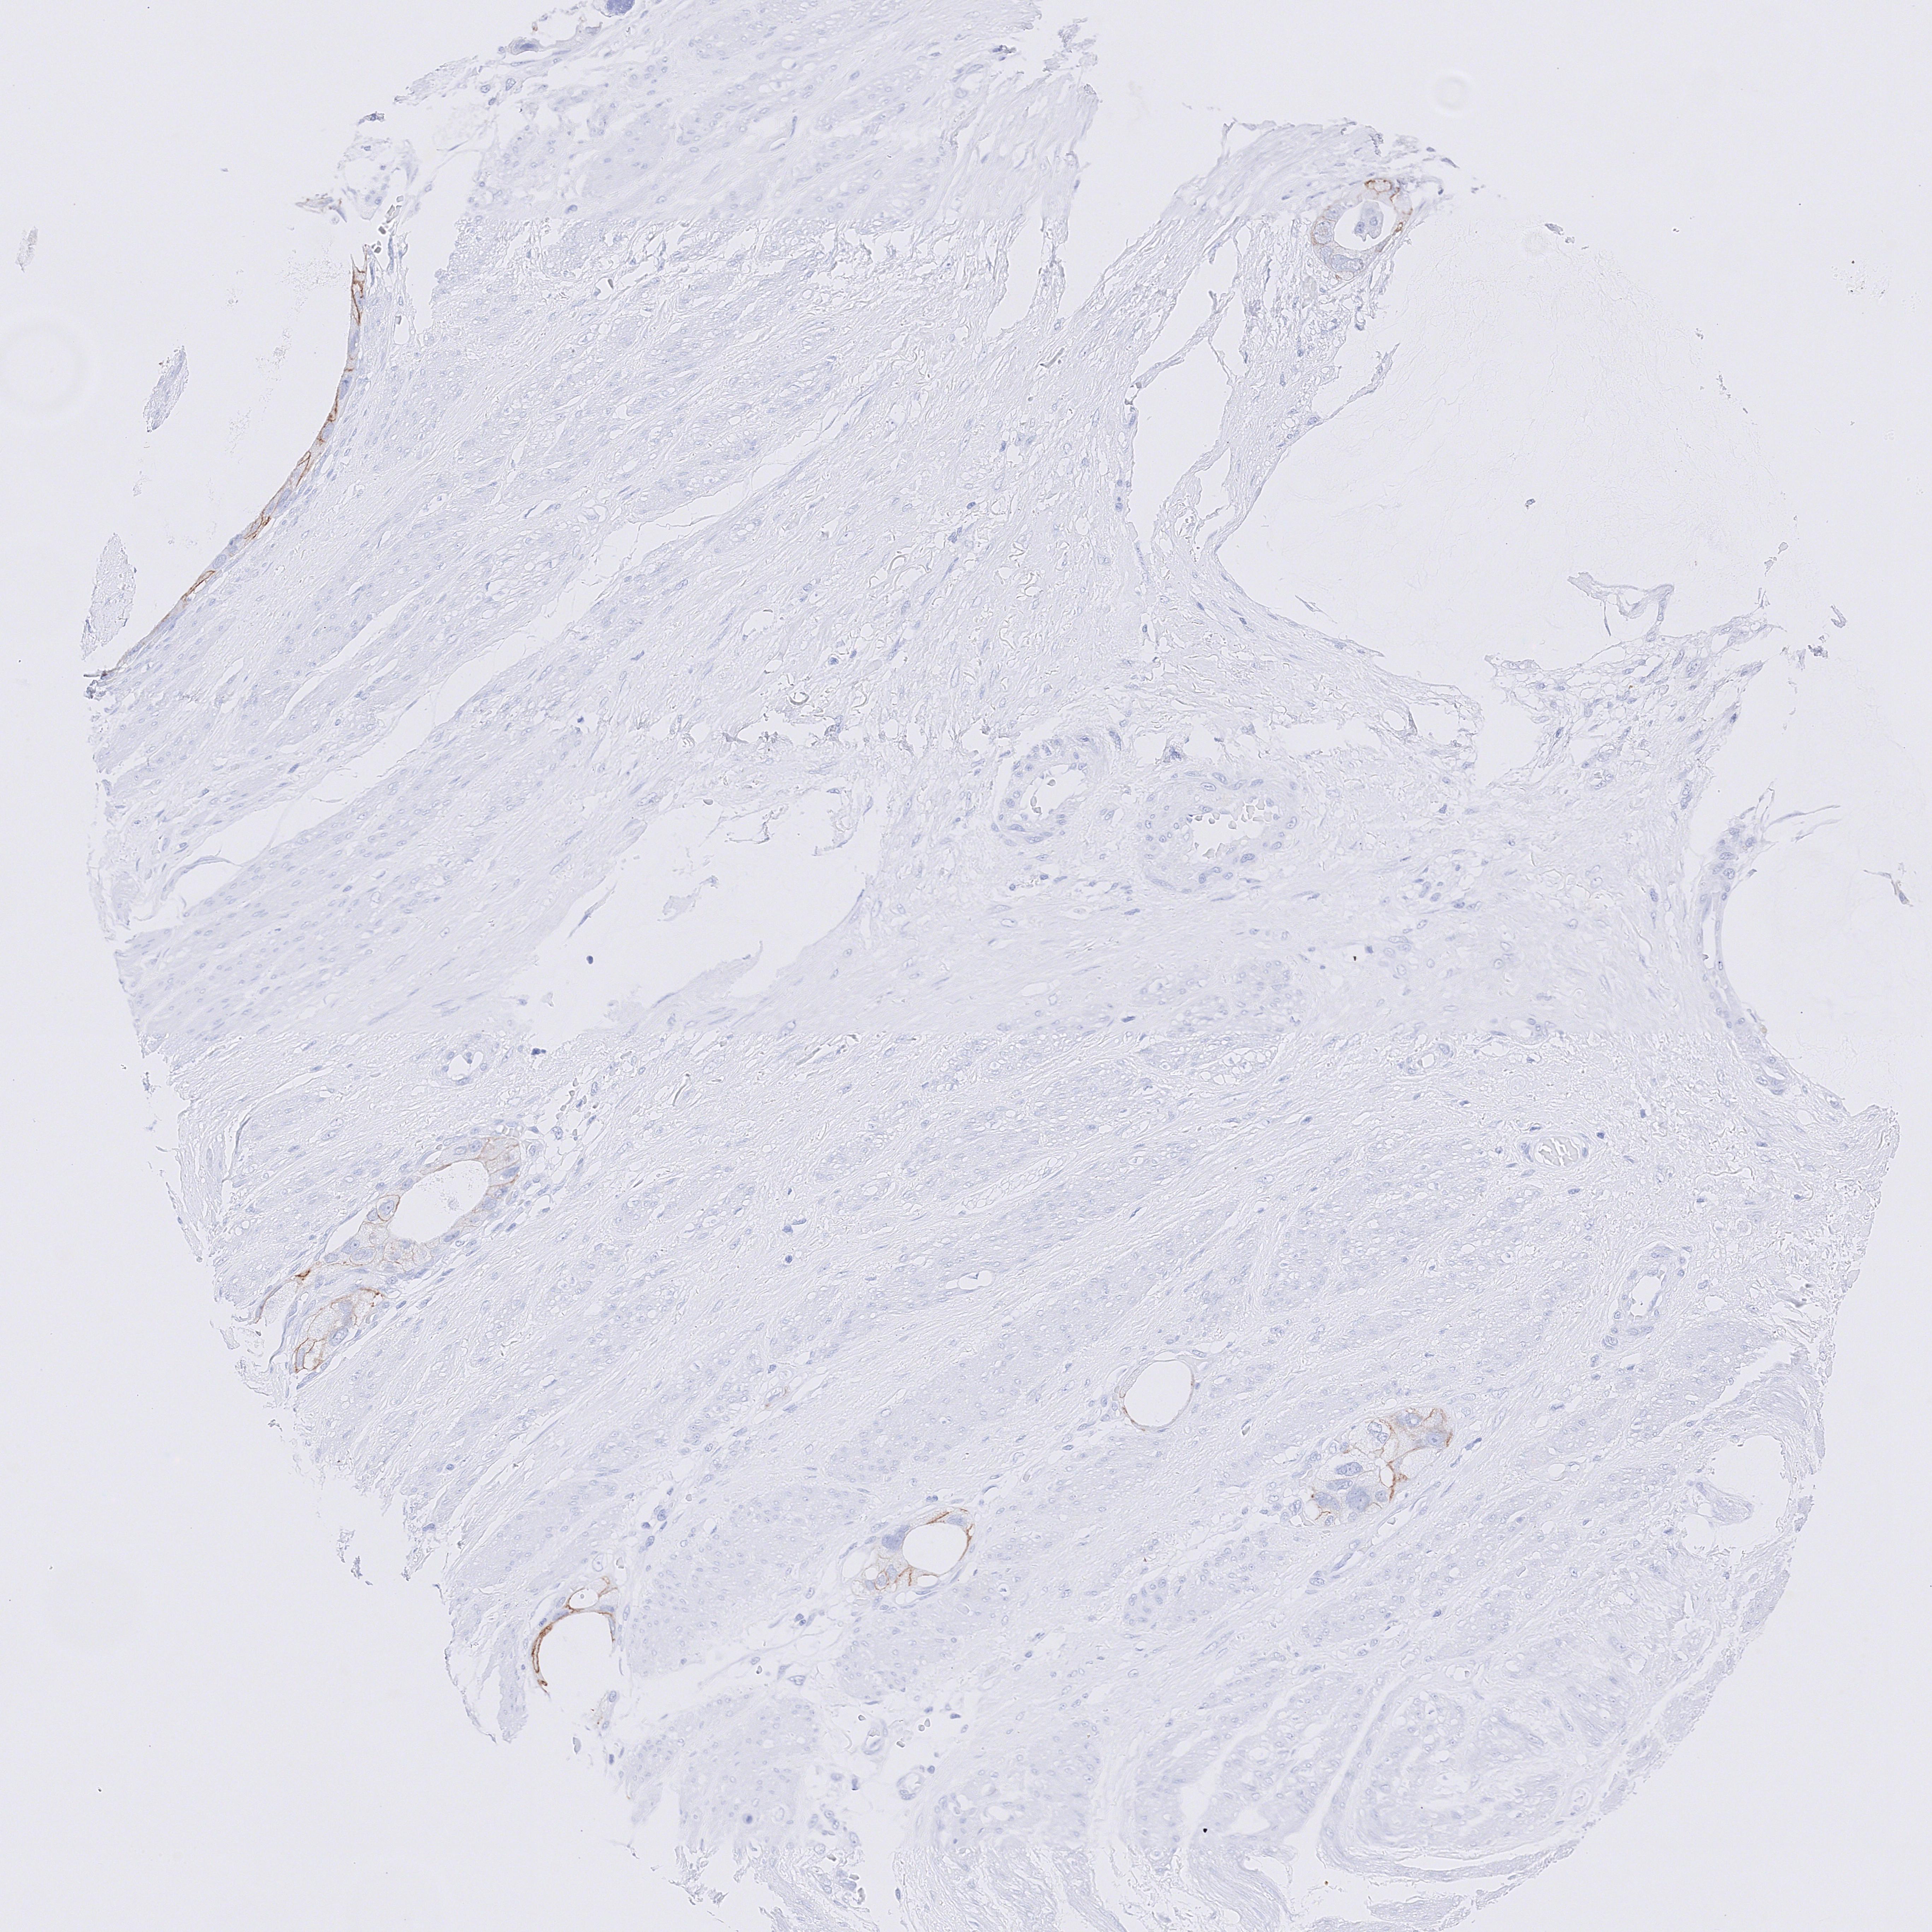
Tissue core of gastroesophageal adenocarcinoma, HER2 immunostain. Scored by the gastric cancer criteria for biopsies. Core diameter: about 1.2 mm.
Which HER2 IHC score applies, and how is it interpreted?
IHC score 3+, positive.